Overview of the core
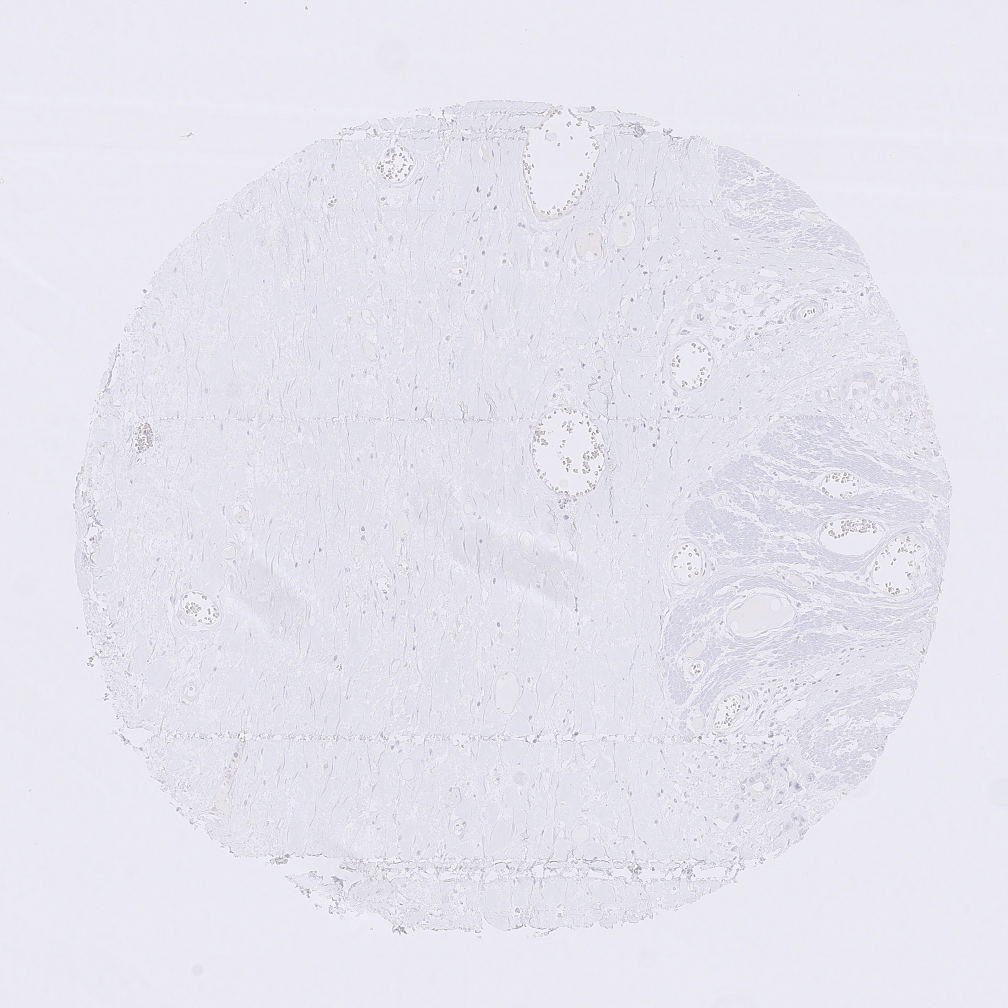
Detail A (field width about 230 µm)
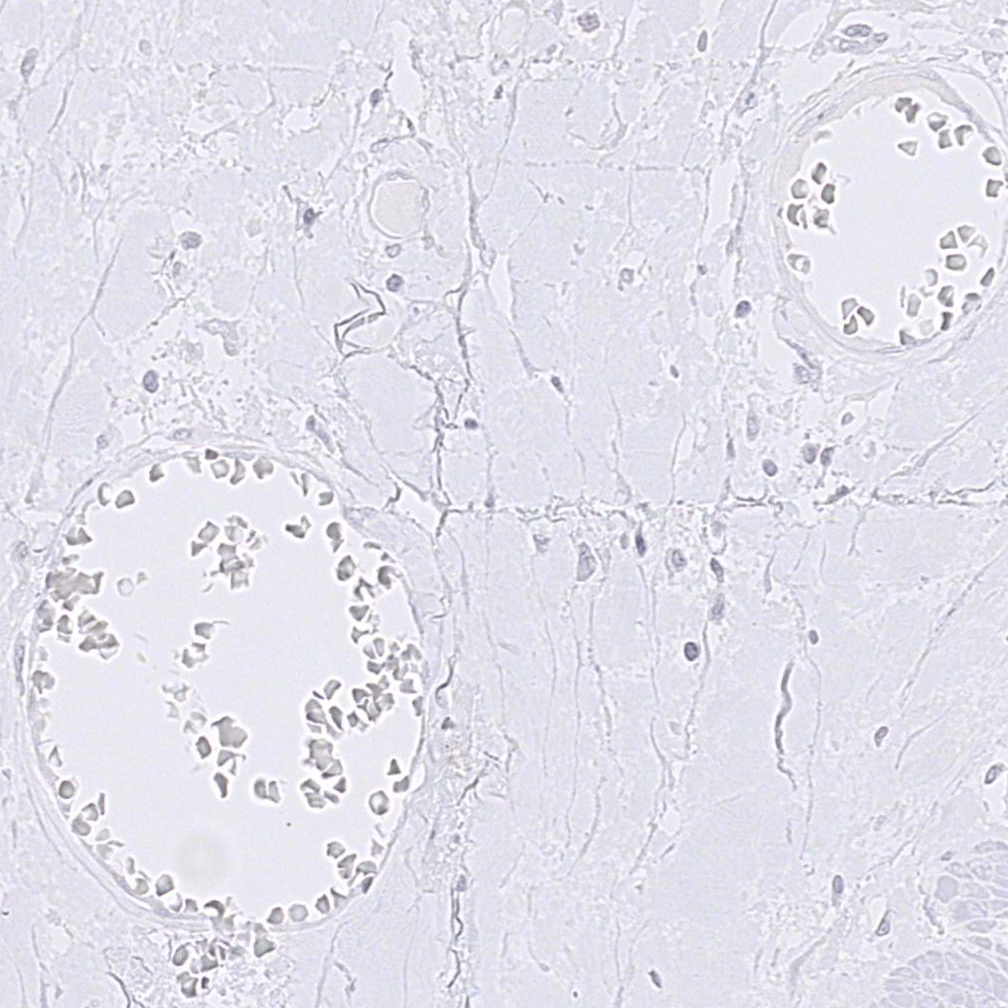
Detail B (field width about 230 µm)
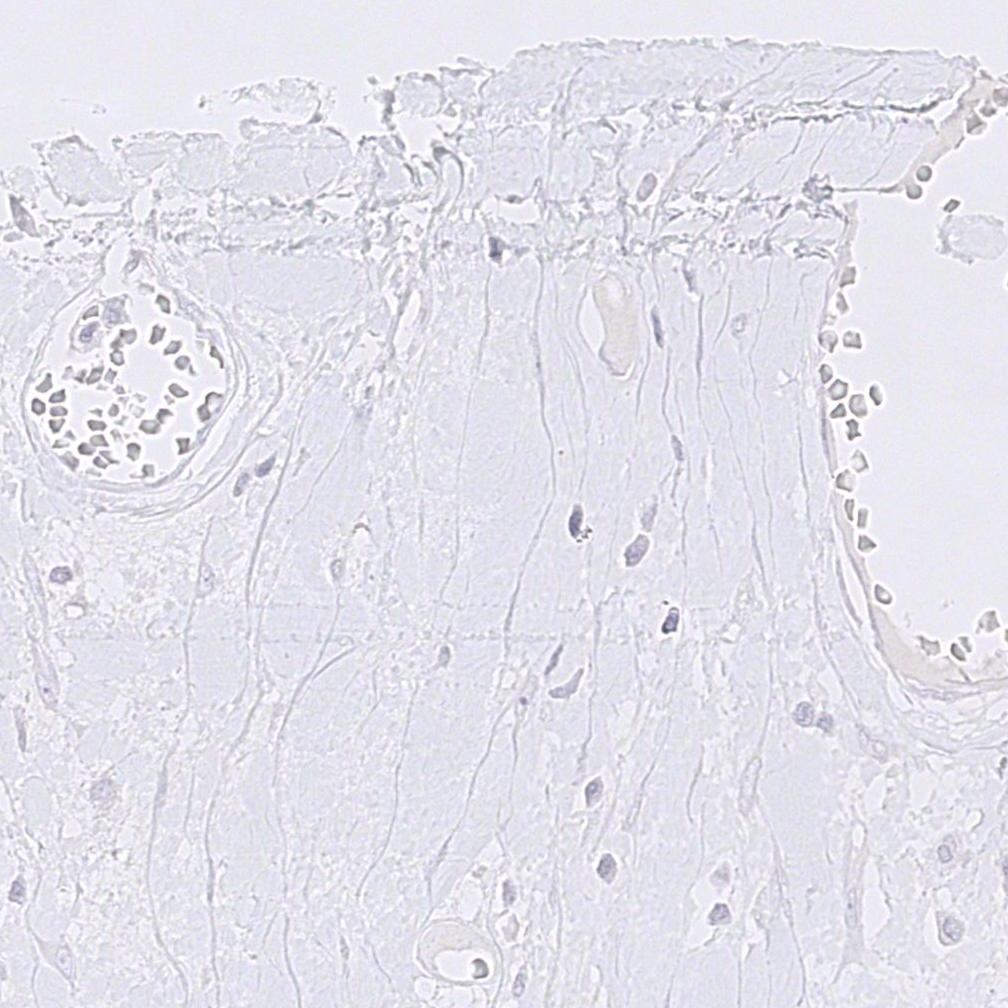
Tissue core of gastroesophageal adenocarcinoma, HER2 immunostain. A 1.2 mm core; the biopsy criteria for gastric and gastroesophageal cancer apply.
{"her2_score": "0", "interpretation": "negative"}